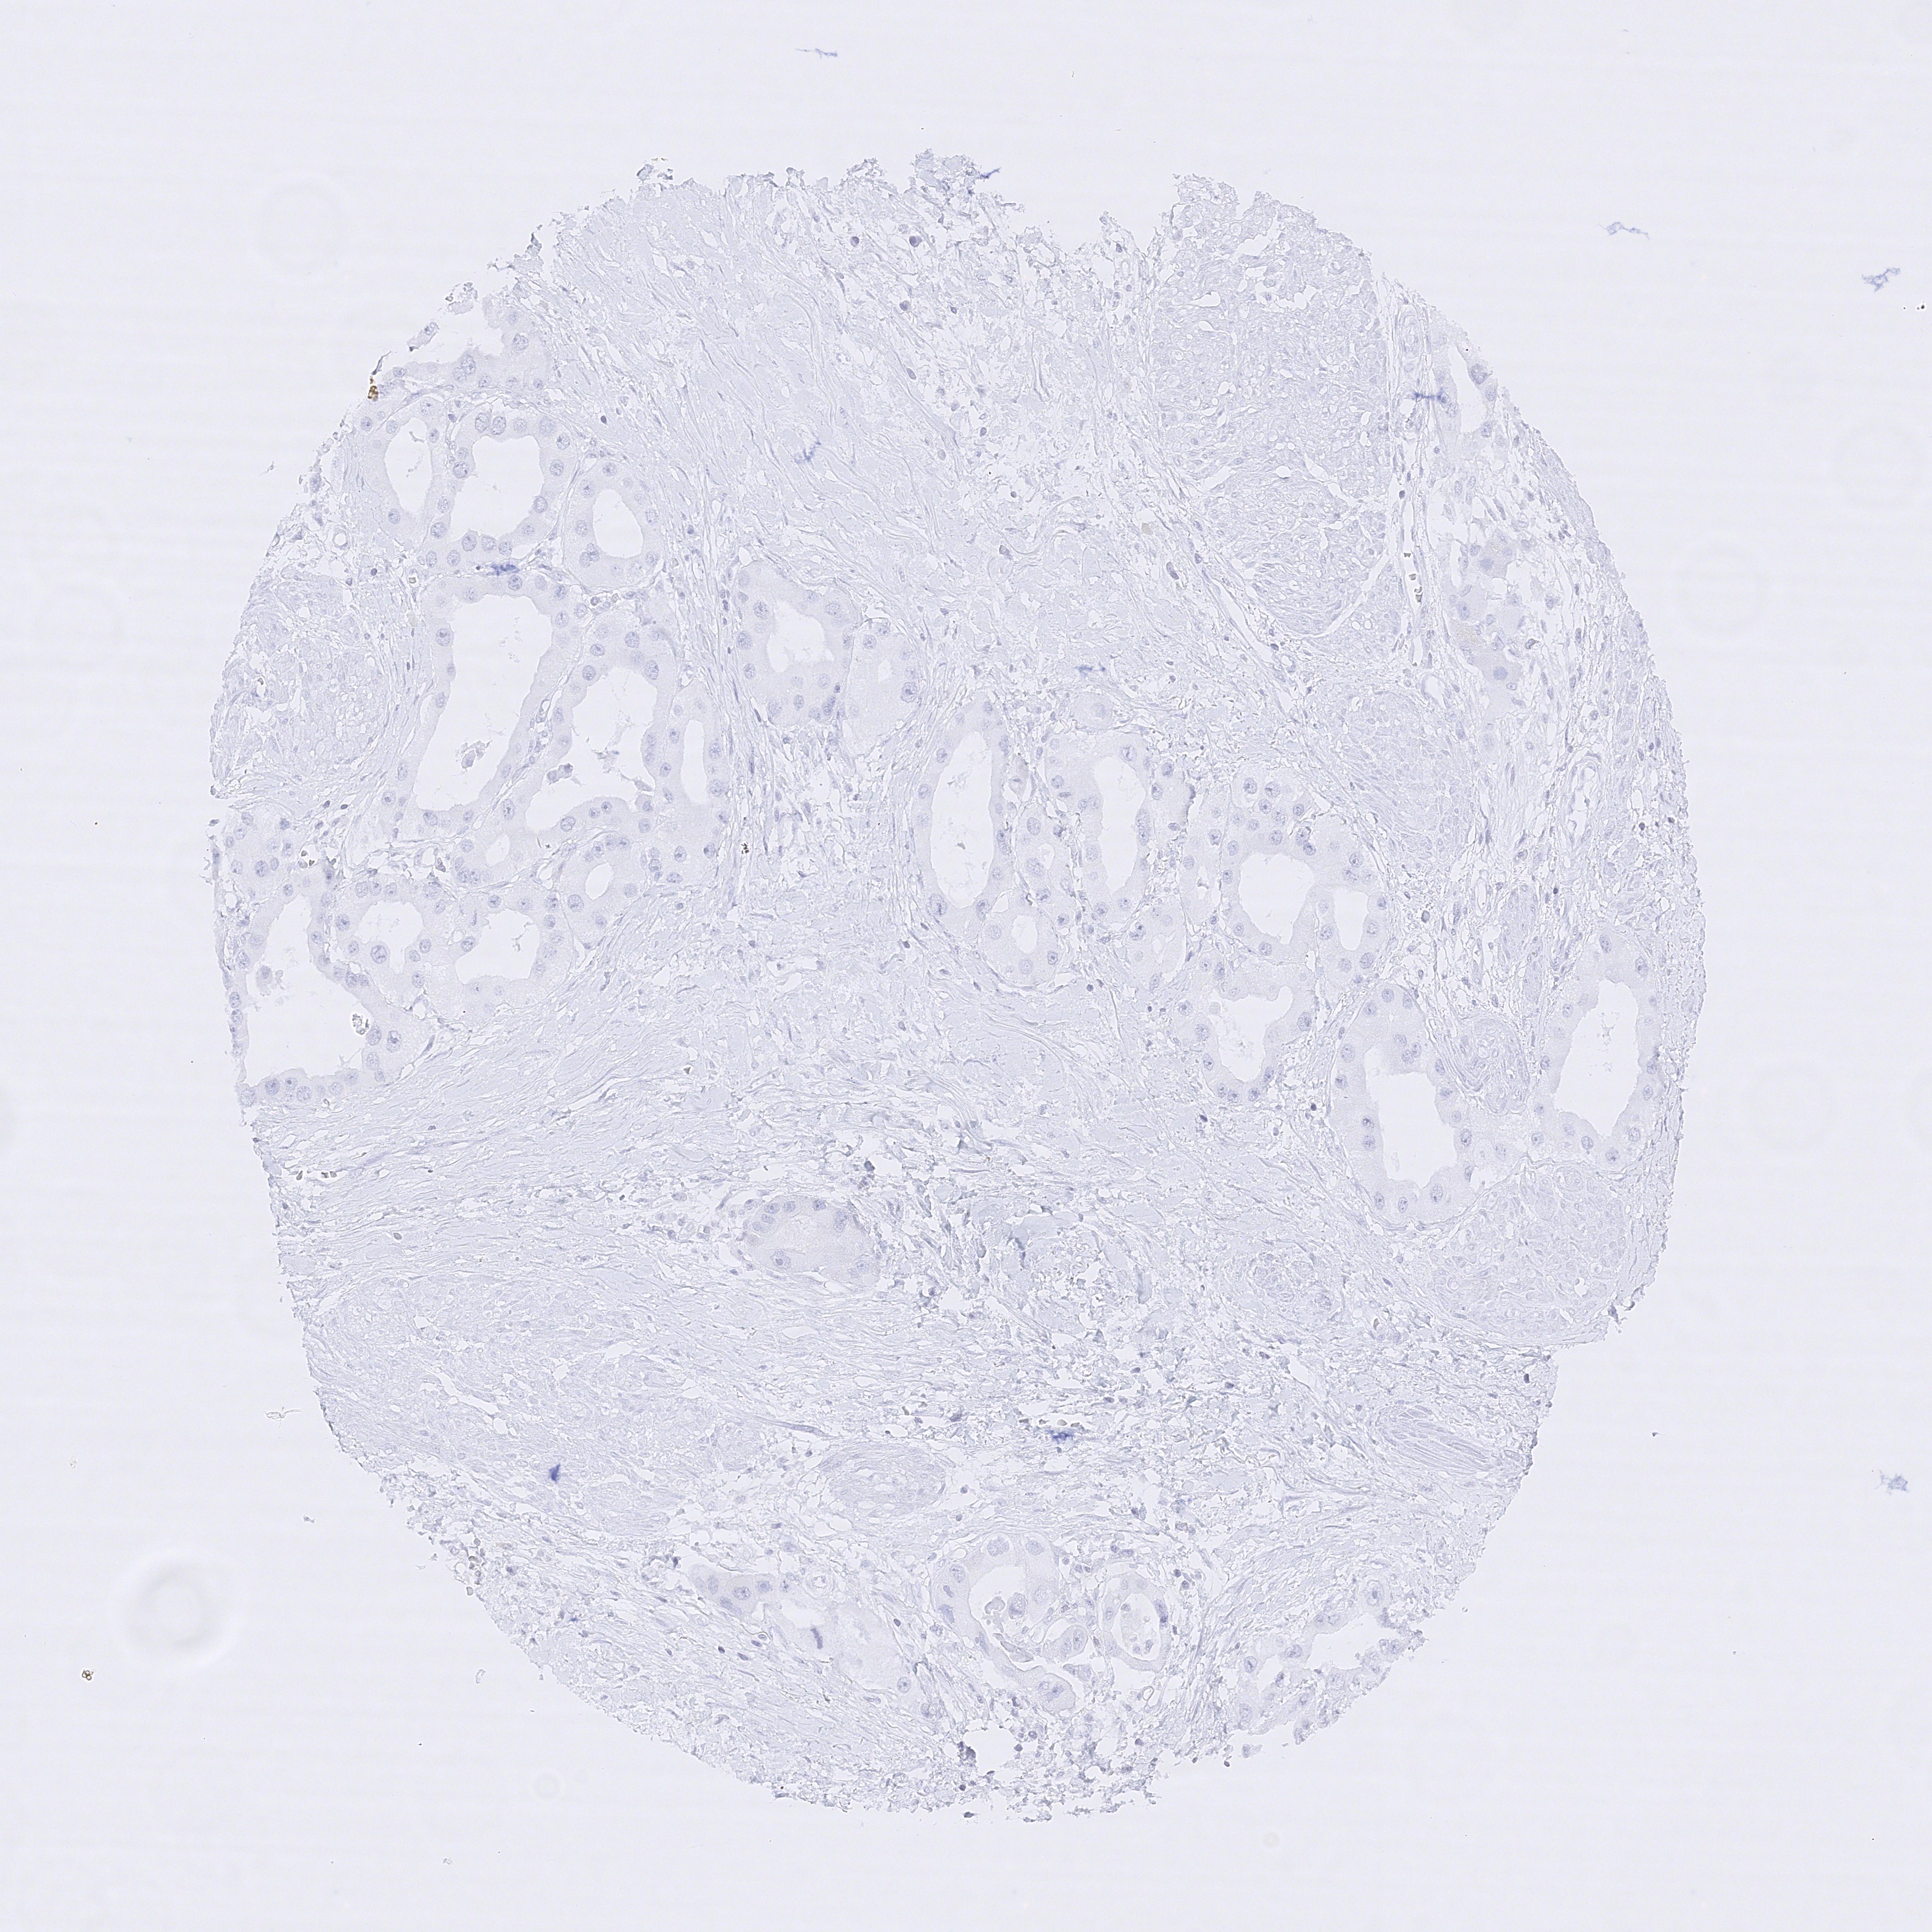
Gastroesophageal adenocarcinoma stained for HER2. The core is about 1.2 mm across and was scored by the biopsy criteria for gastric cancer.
IHC score: 0
Interpretation: negative